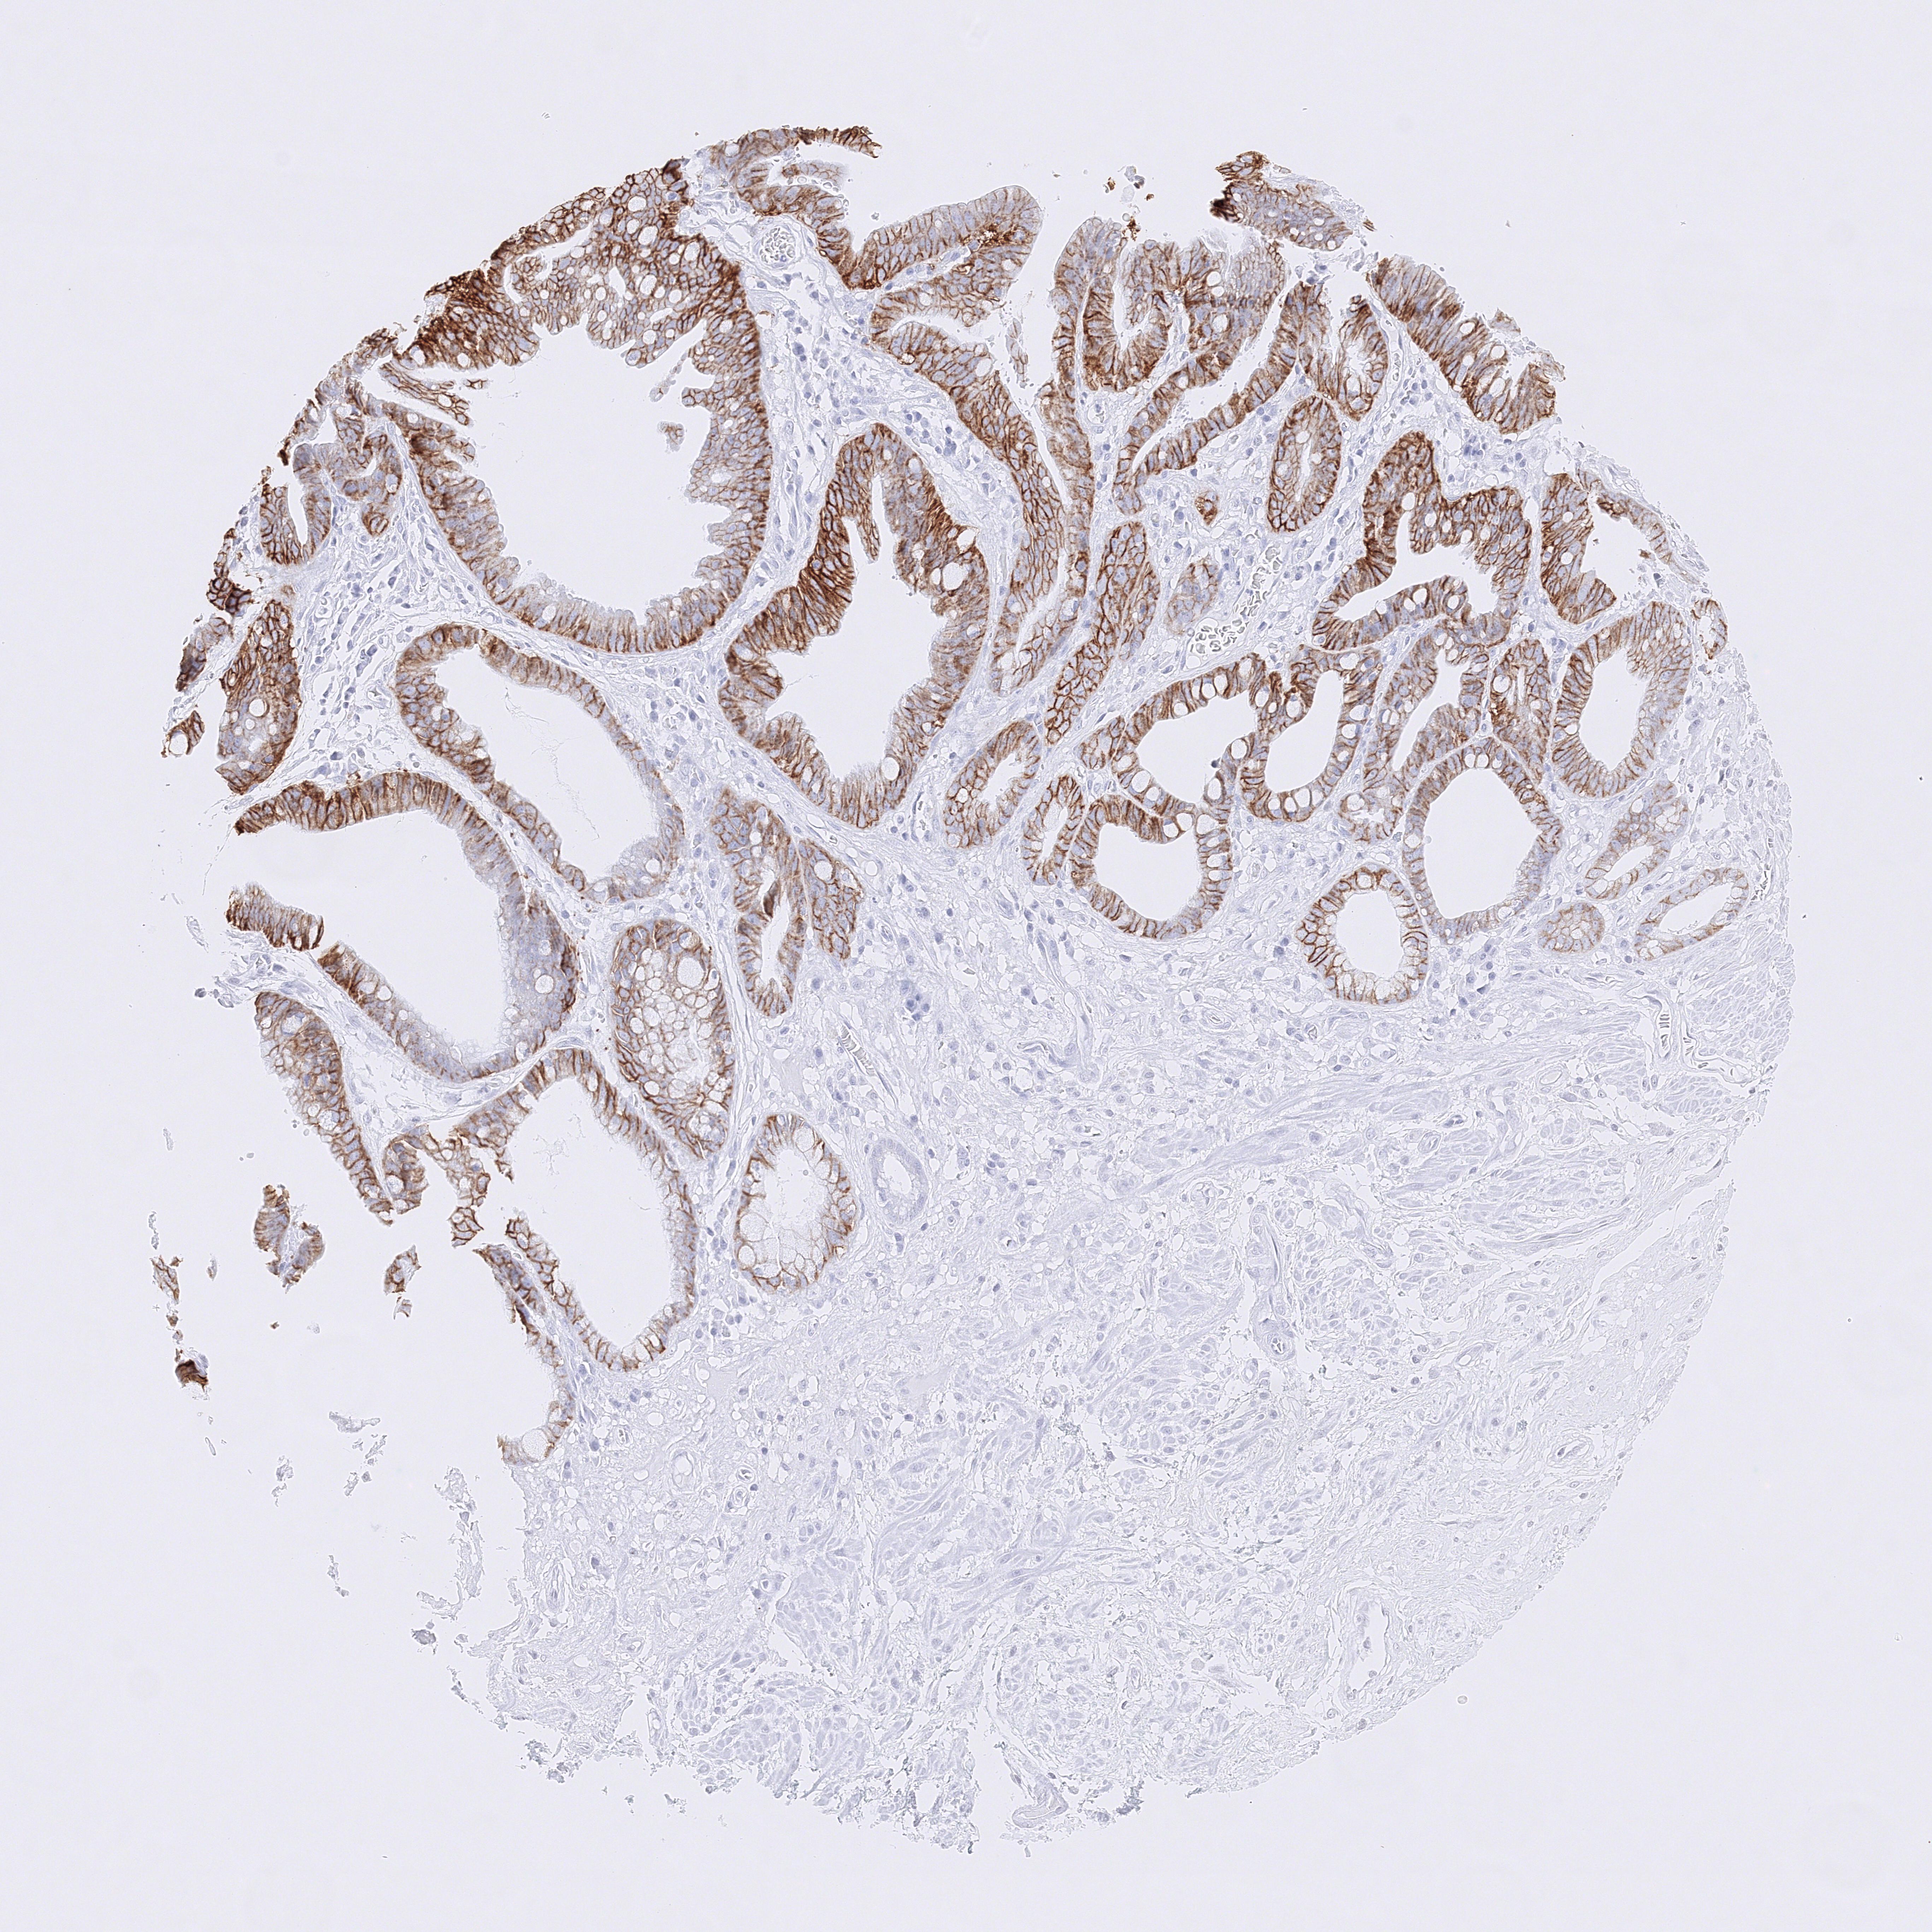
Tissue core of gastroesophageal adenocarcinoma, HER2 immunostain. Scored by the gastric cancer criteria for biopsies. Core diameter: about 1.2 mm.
IHC score: 3+
Interpretation: positive